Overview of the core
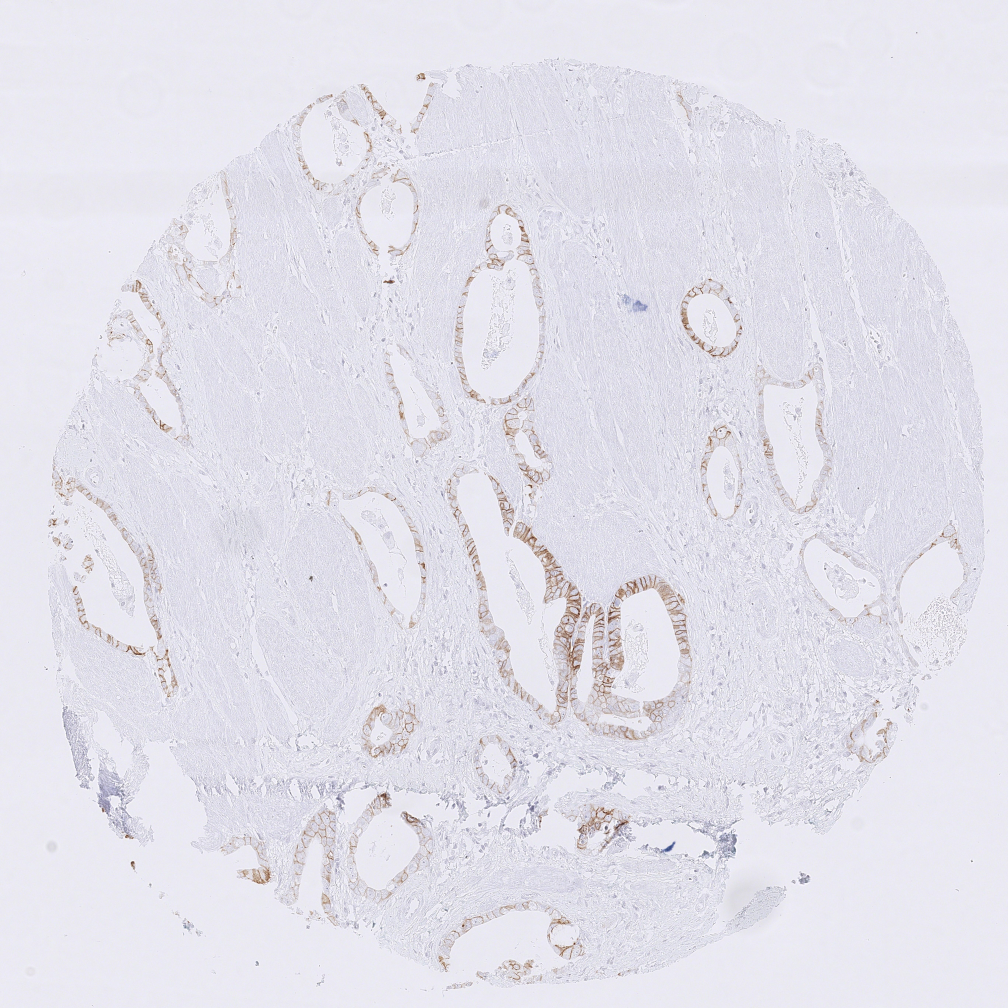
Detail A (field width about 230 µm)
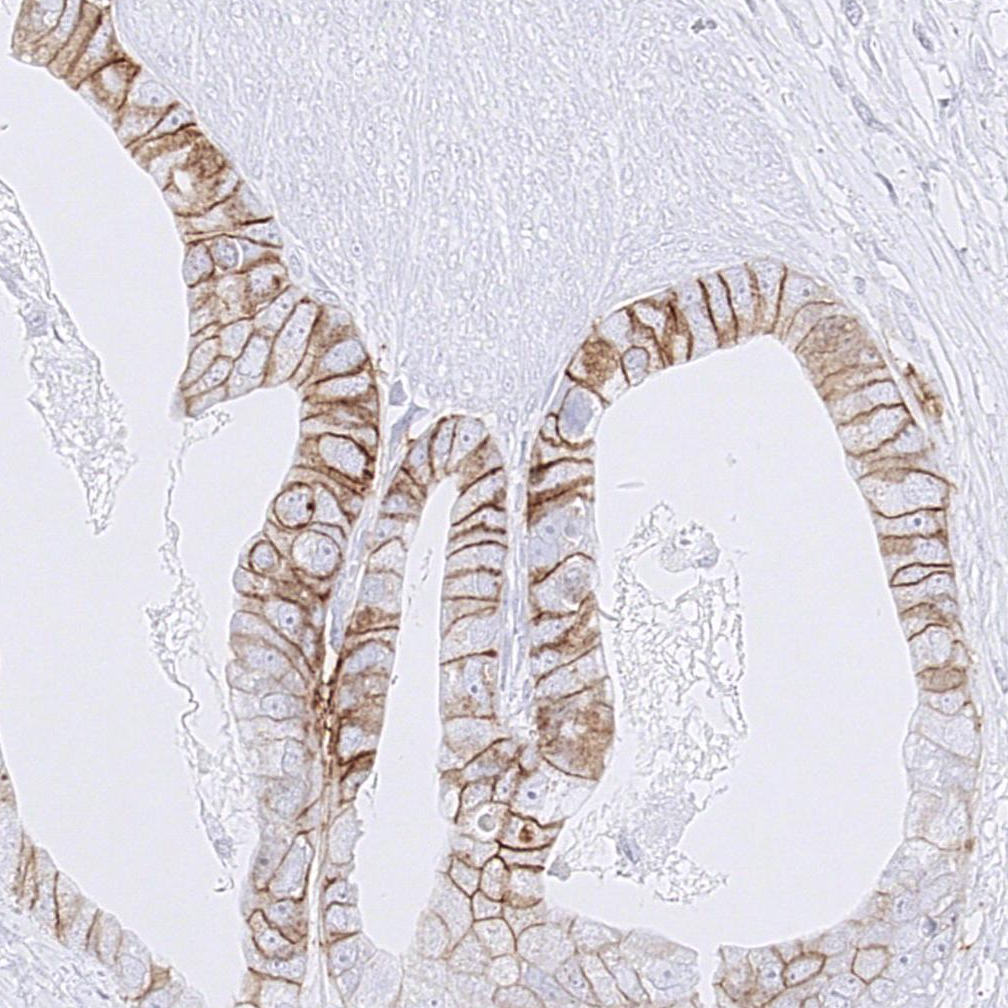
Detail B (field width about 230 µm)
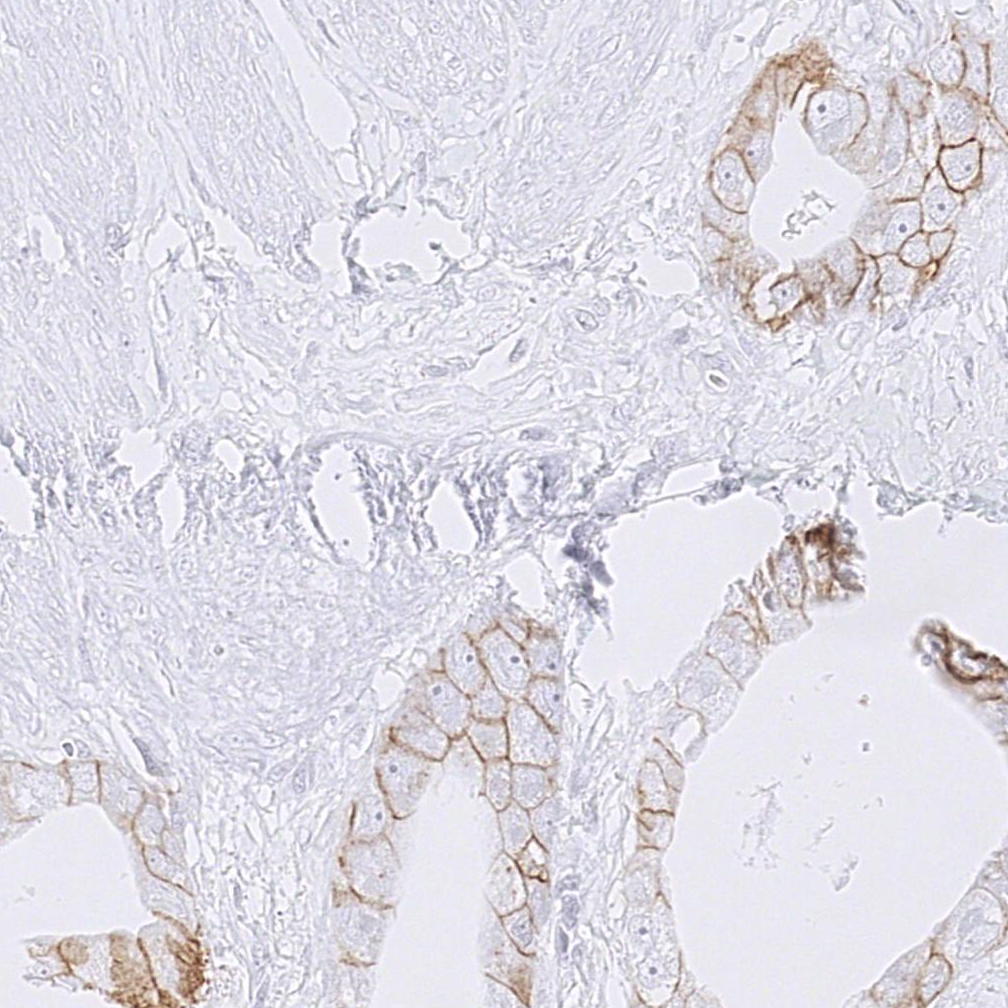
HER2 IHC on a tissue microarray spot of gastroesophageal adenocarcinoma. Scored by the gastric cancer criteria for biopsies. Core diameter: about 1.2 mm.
Score 3+, which is positive.